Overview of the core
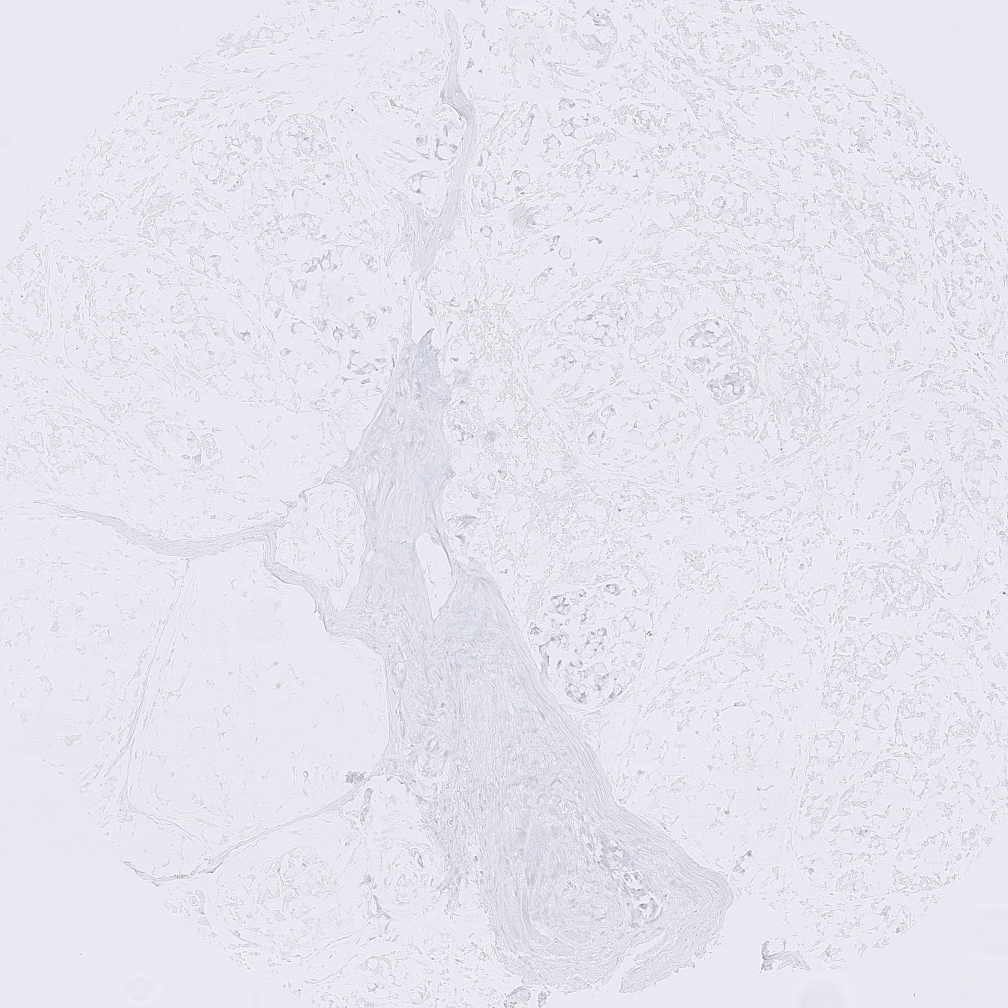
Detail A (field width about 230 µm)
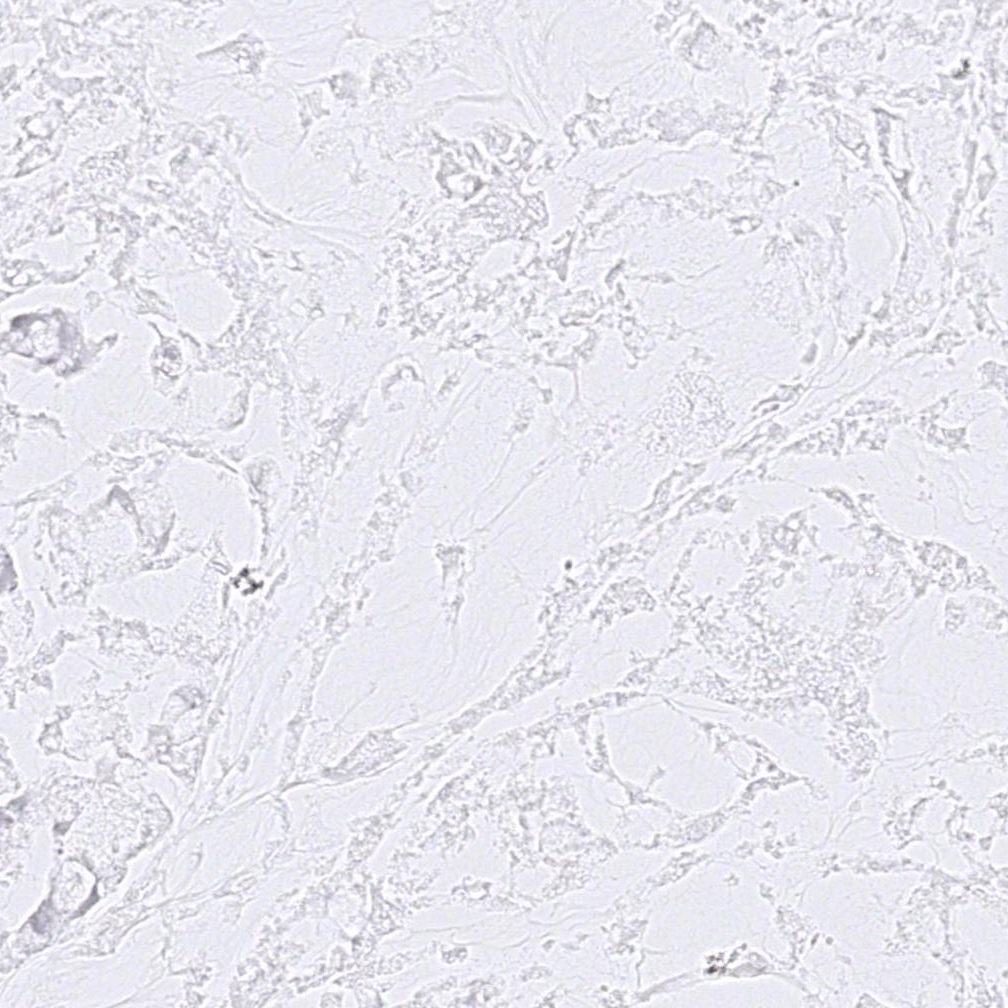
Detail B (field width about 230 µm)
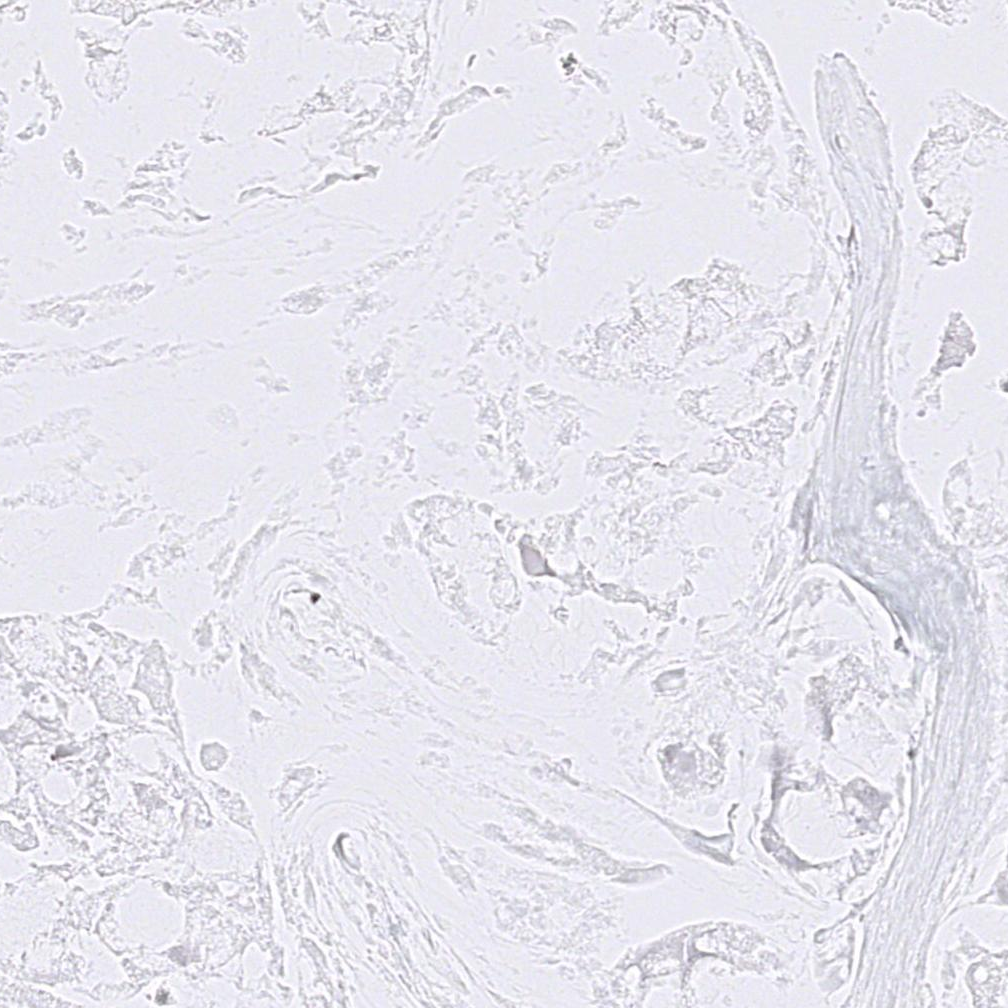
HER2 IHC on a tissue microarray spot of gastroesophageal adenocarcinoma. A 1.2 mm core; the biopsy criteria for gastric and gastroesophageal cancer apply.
Negative for HER2 by immunohistochemistry (score 0).